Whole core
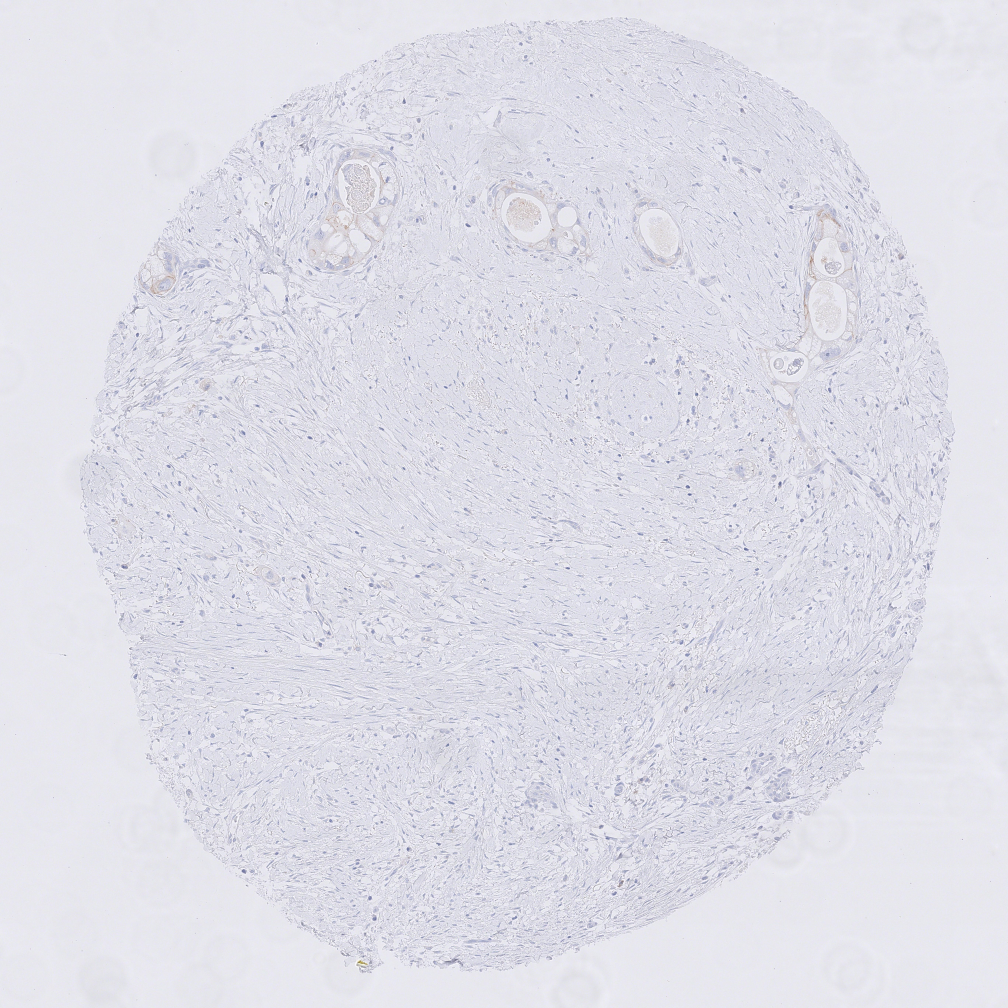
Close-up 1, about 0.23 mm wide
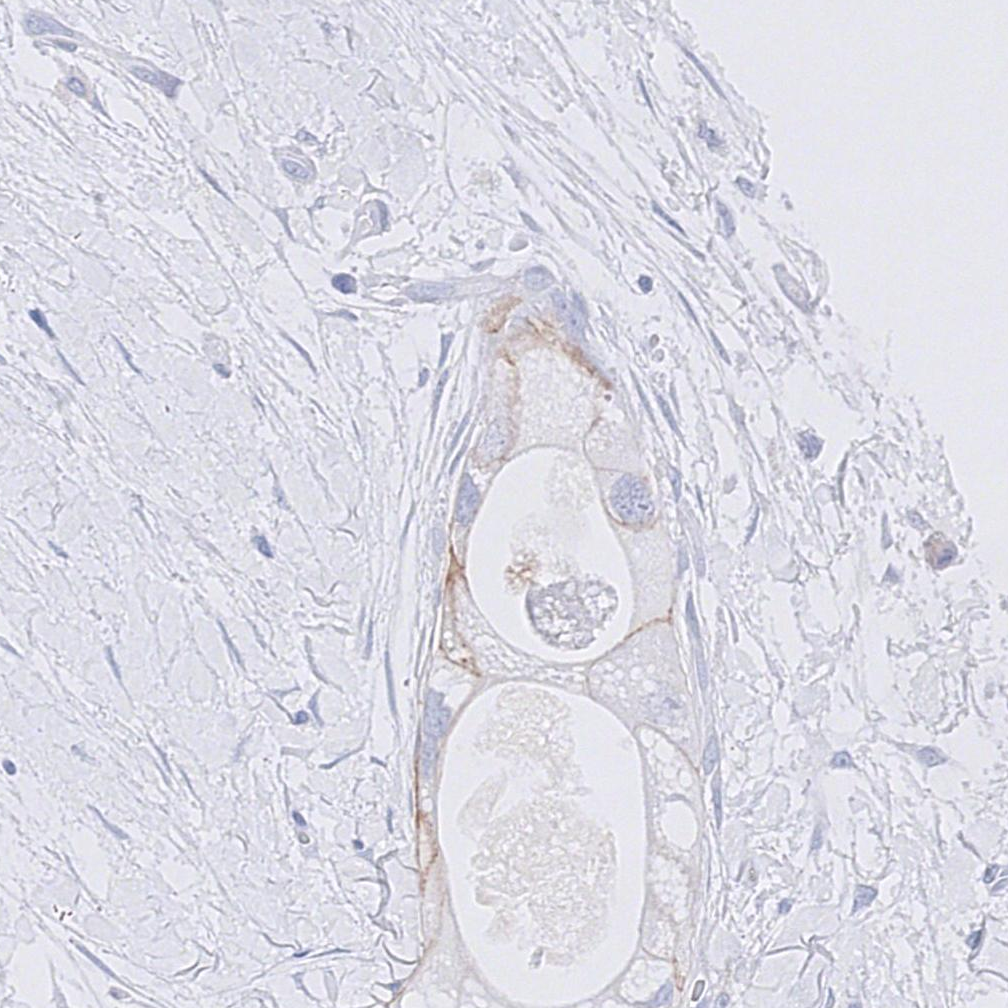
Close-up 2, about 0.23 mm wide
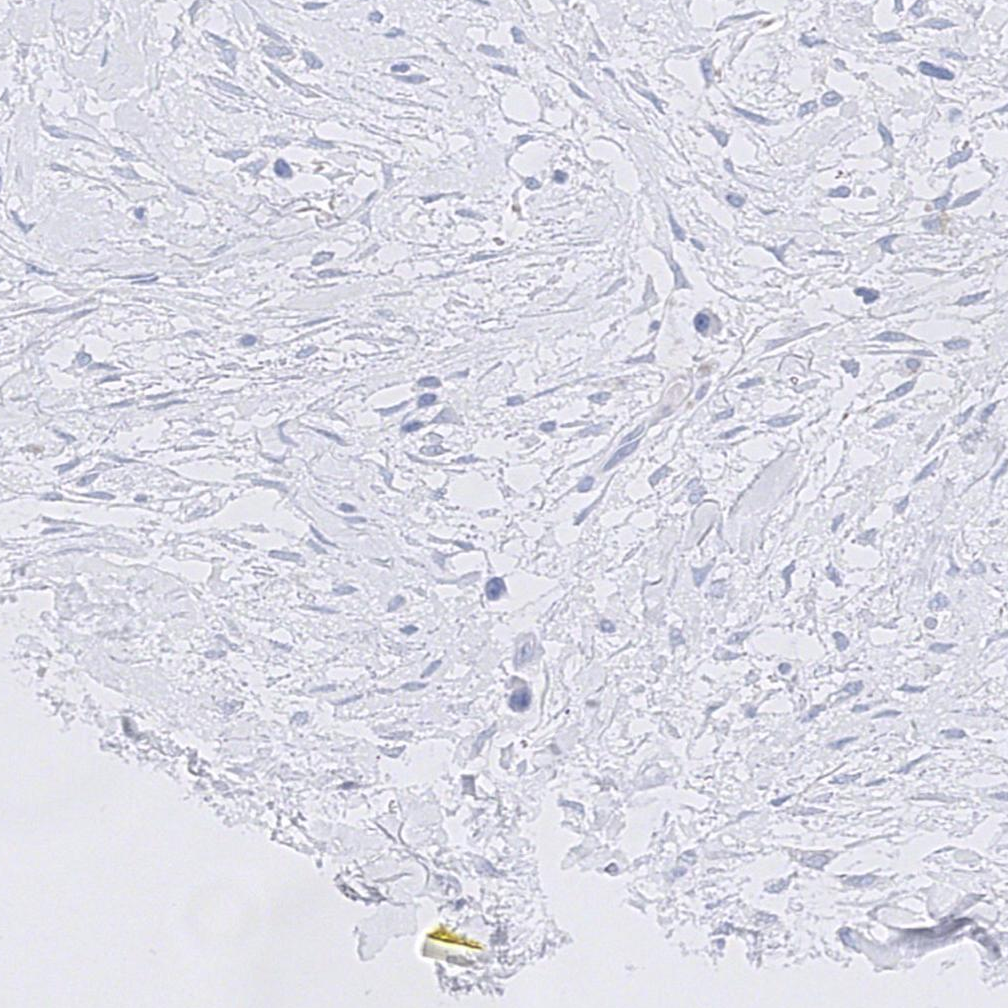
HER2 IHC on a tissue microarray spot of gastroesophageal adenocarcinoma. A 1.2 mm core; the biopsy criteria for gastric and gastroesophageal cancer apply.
HER2 status: negative